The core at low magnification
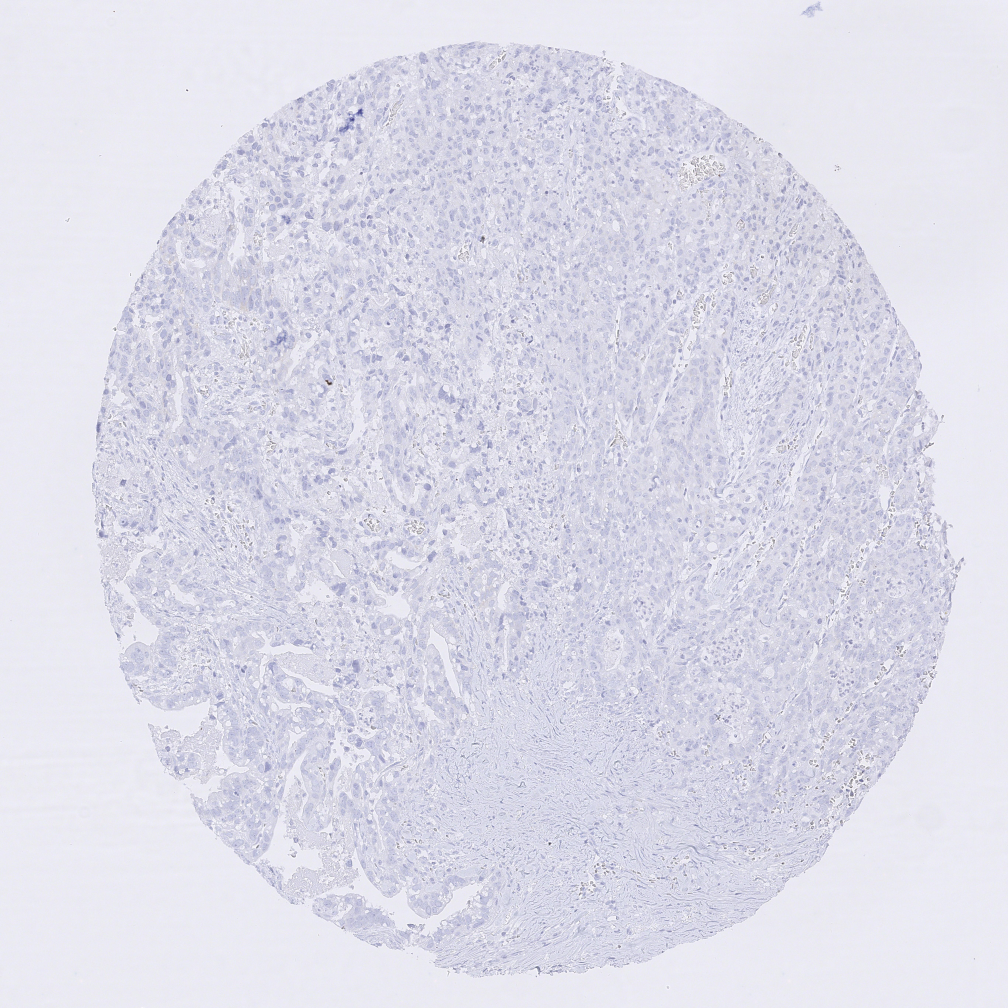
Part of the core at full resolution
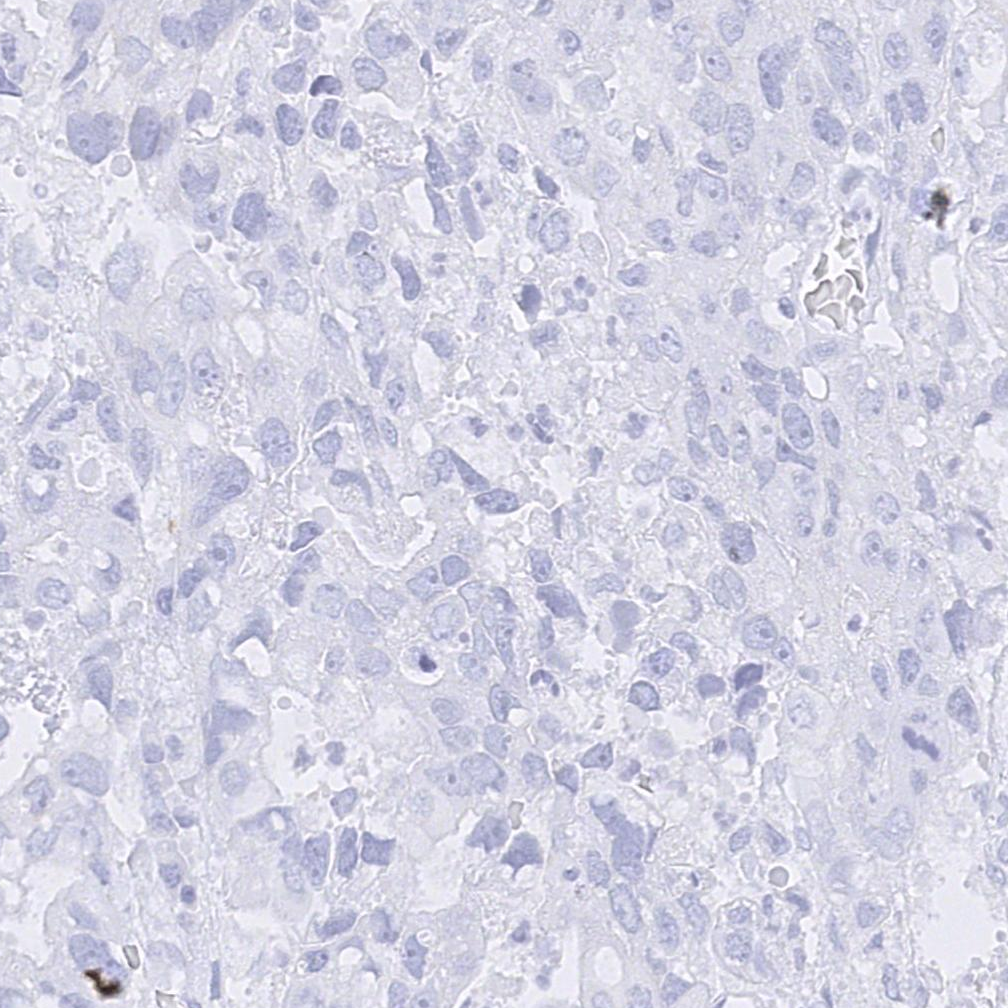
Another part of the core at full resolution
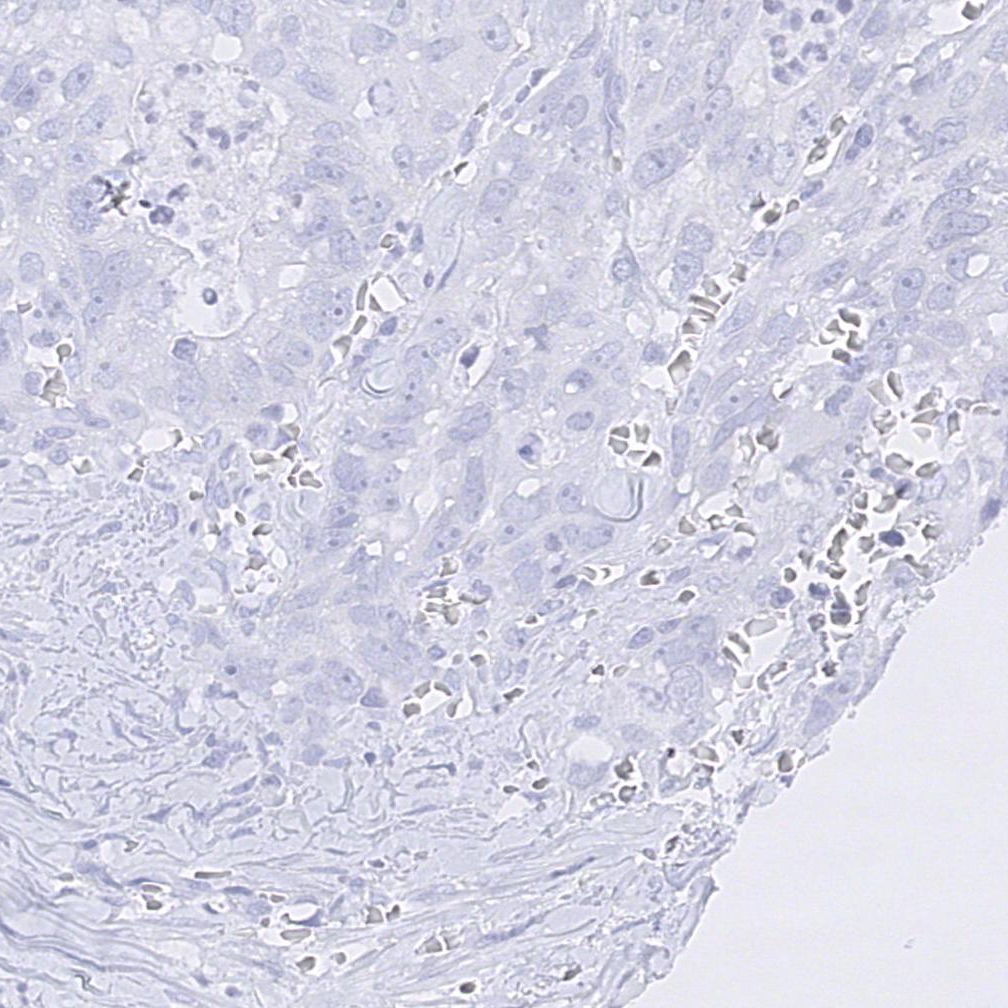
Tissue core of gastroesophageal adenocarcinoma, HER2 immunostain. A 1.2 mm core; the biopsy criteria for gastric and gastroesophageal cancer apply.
IHC score: 0, negative. This score means no membrane staining, or staining in fewer than 5 tumor cells.